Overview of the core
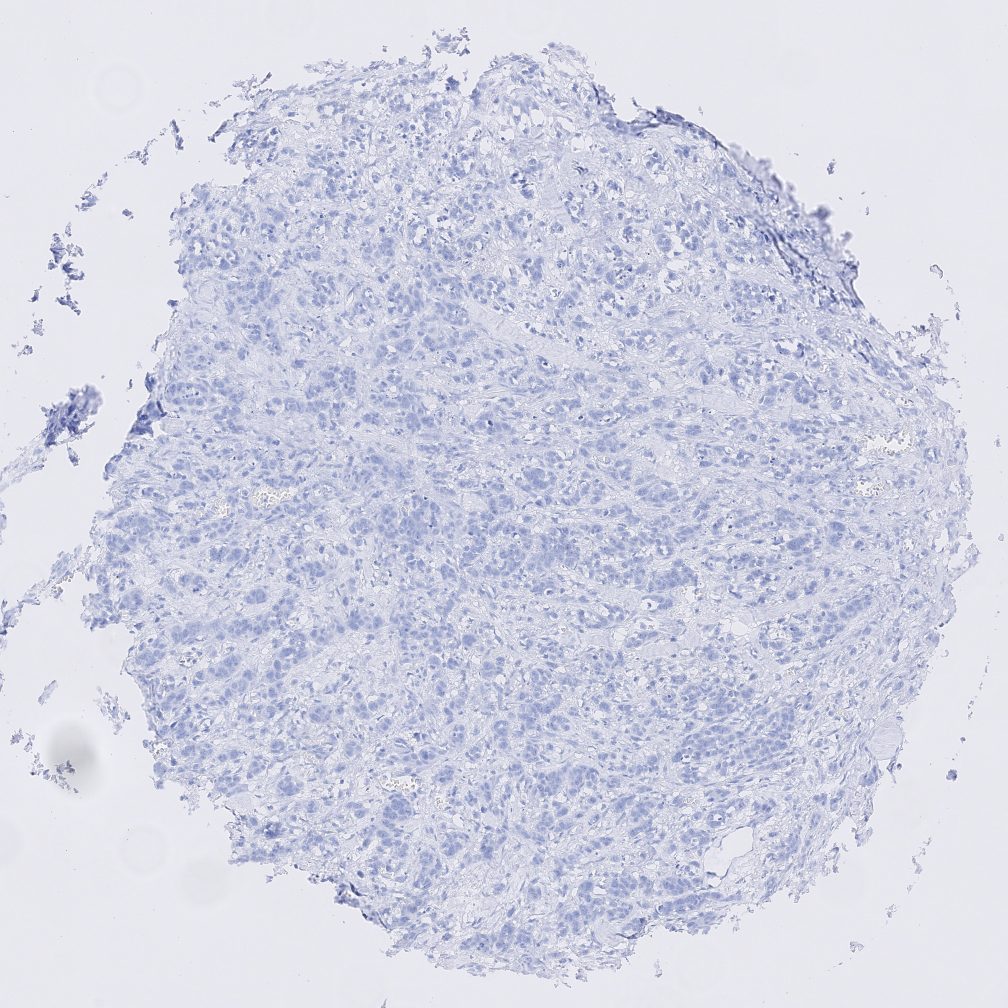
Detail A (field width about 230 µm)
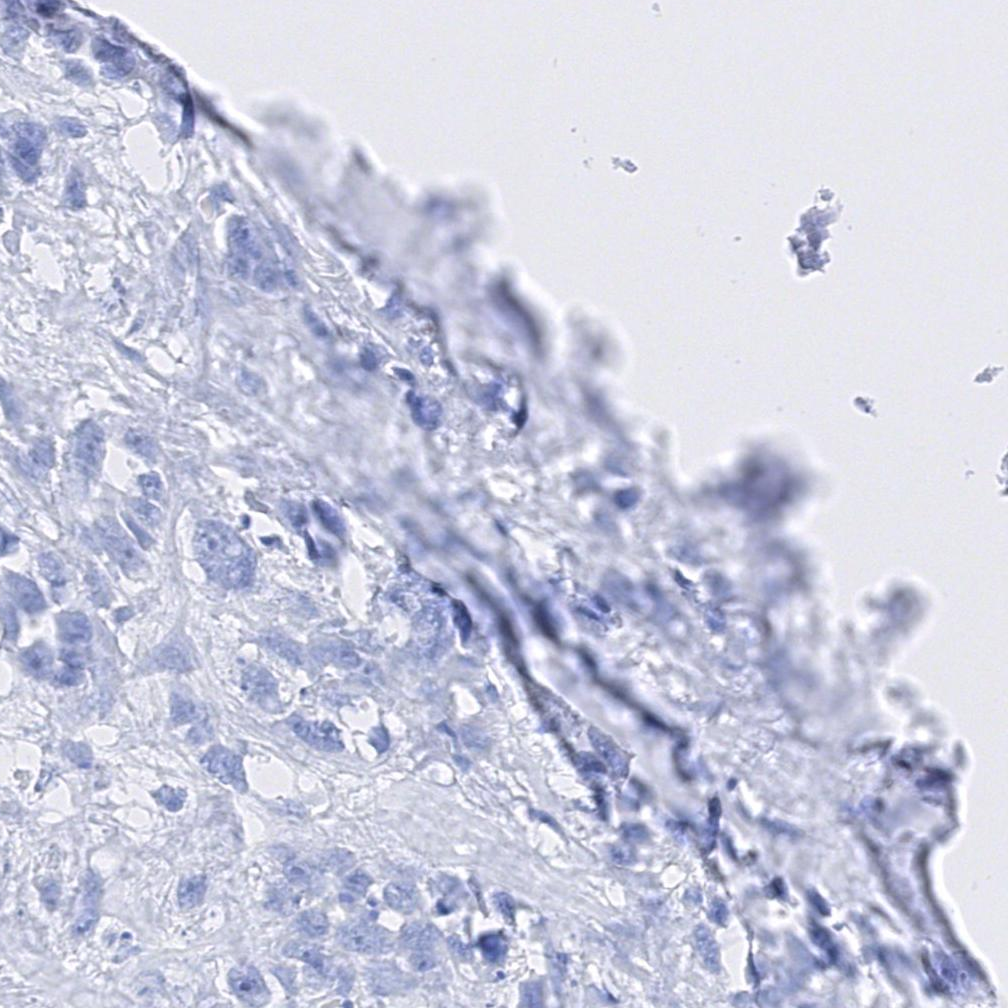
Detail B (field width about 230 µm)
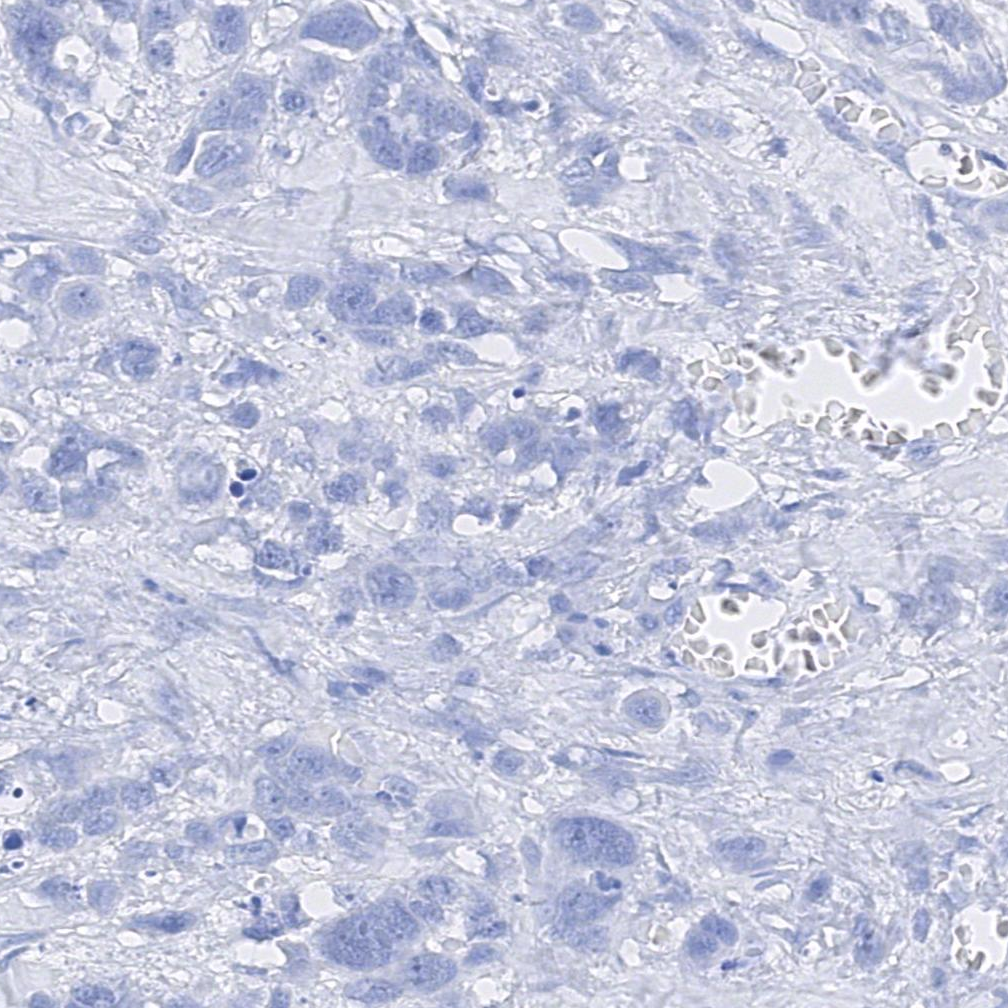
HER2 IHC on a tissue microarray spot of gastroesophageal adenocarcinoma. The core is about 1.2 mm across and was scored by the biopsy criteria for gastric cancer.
This core's HER2 status is negative.